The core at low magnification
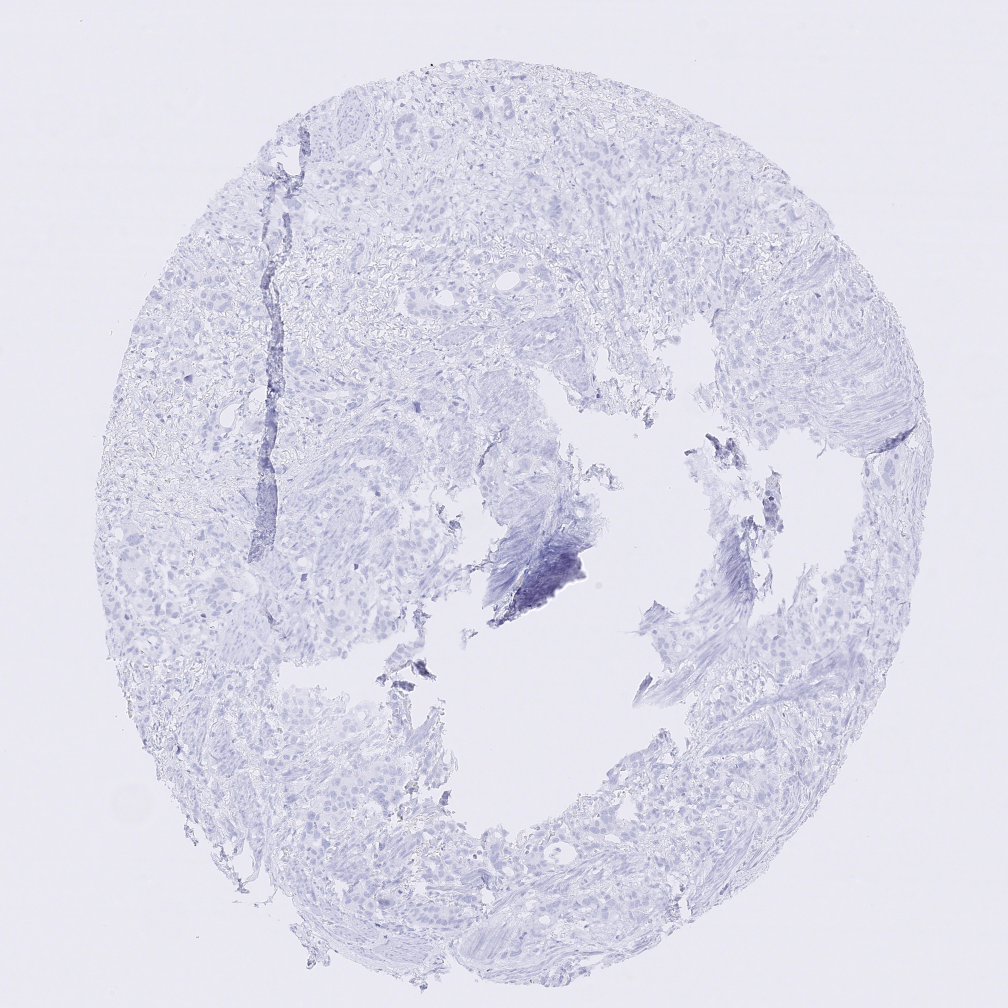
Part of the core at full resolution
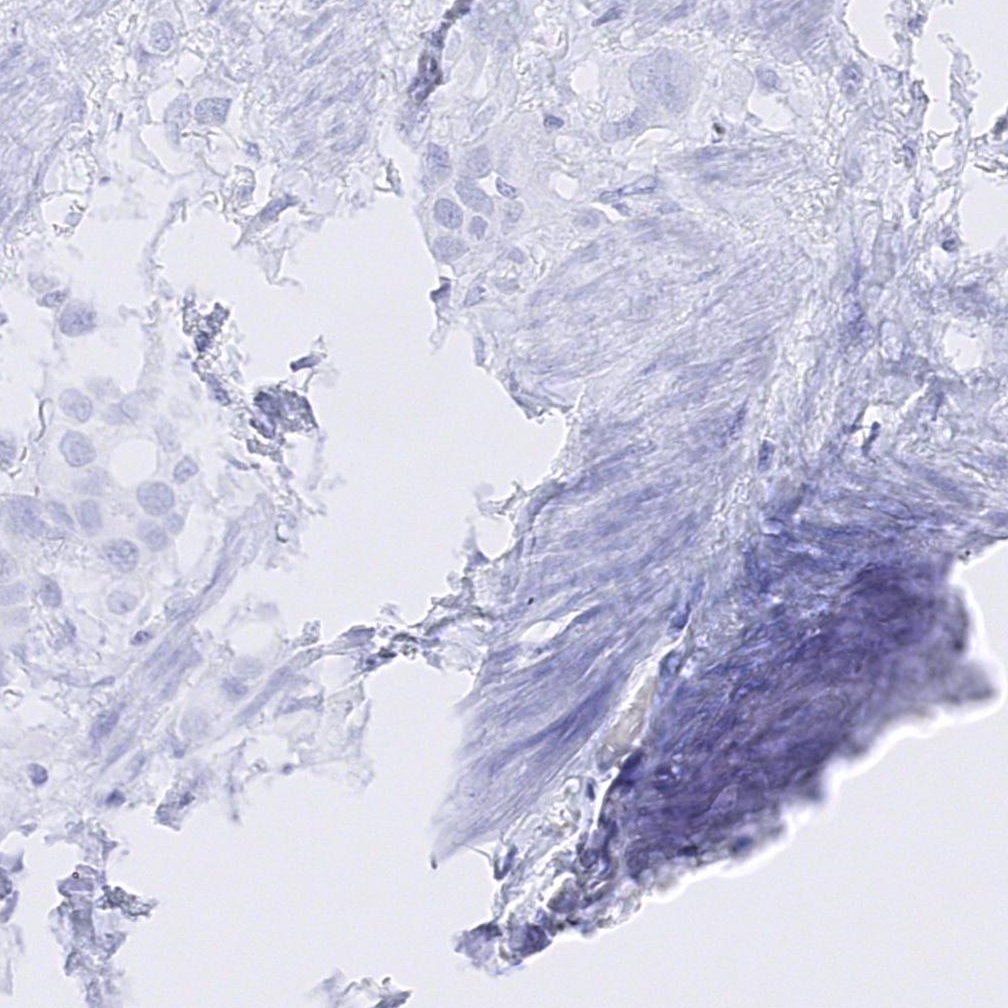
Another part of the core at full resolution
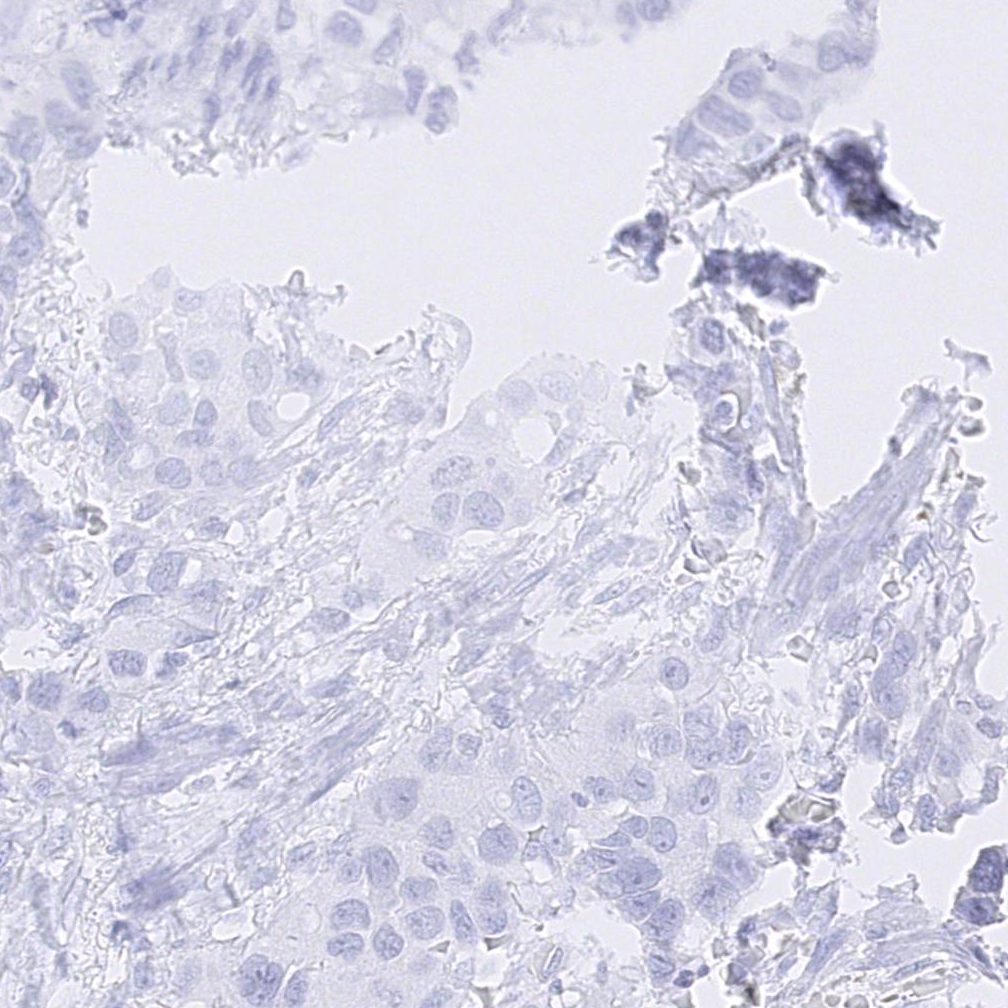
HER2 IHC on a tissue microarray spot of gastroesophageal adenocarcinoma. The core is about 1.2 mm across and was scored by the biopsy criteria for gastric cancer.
IHC score: 0
Interpretation: negative